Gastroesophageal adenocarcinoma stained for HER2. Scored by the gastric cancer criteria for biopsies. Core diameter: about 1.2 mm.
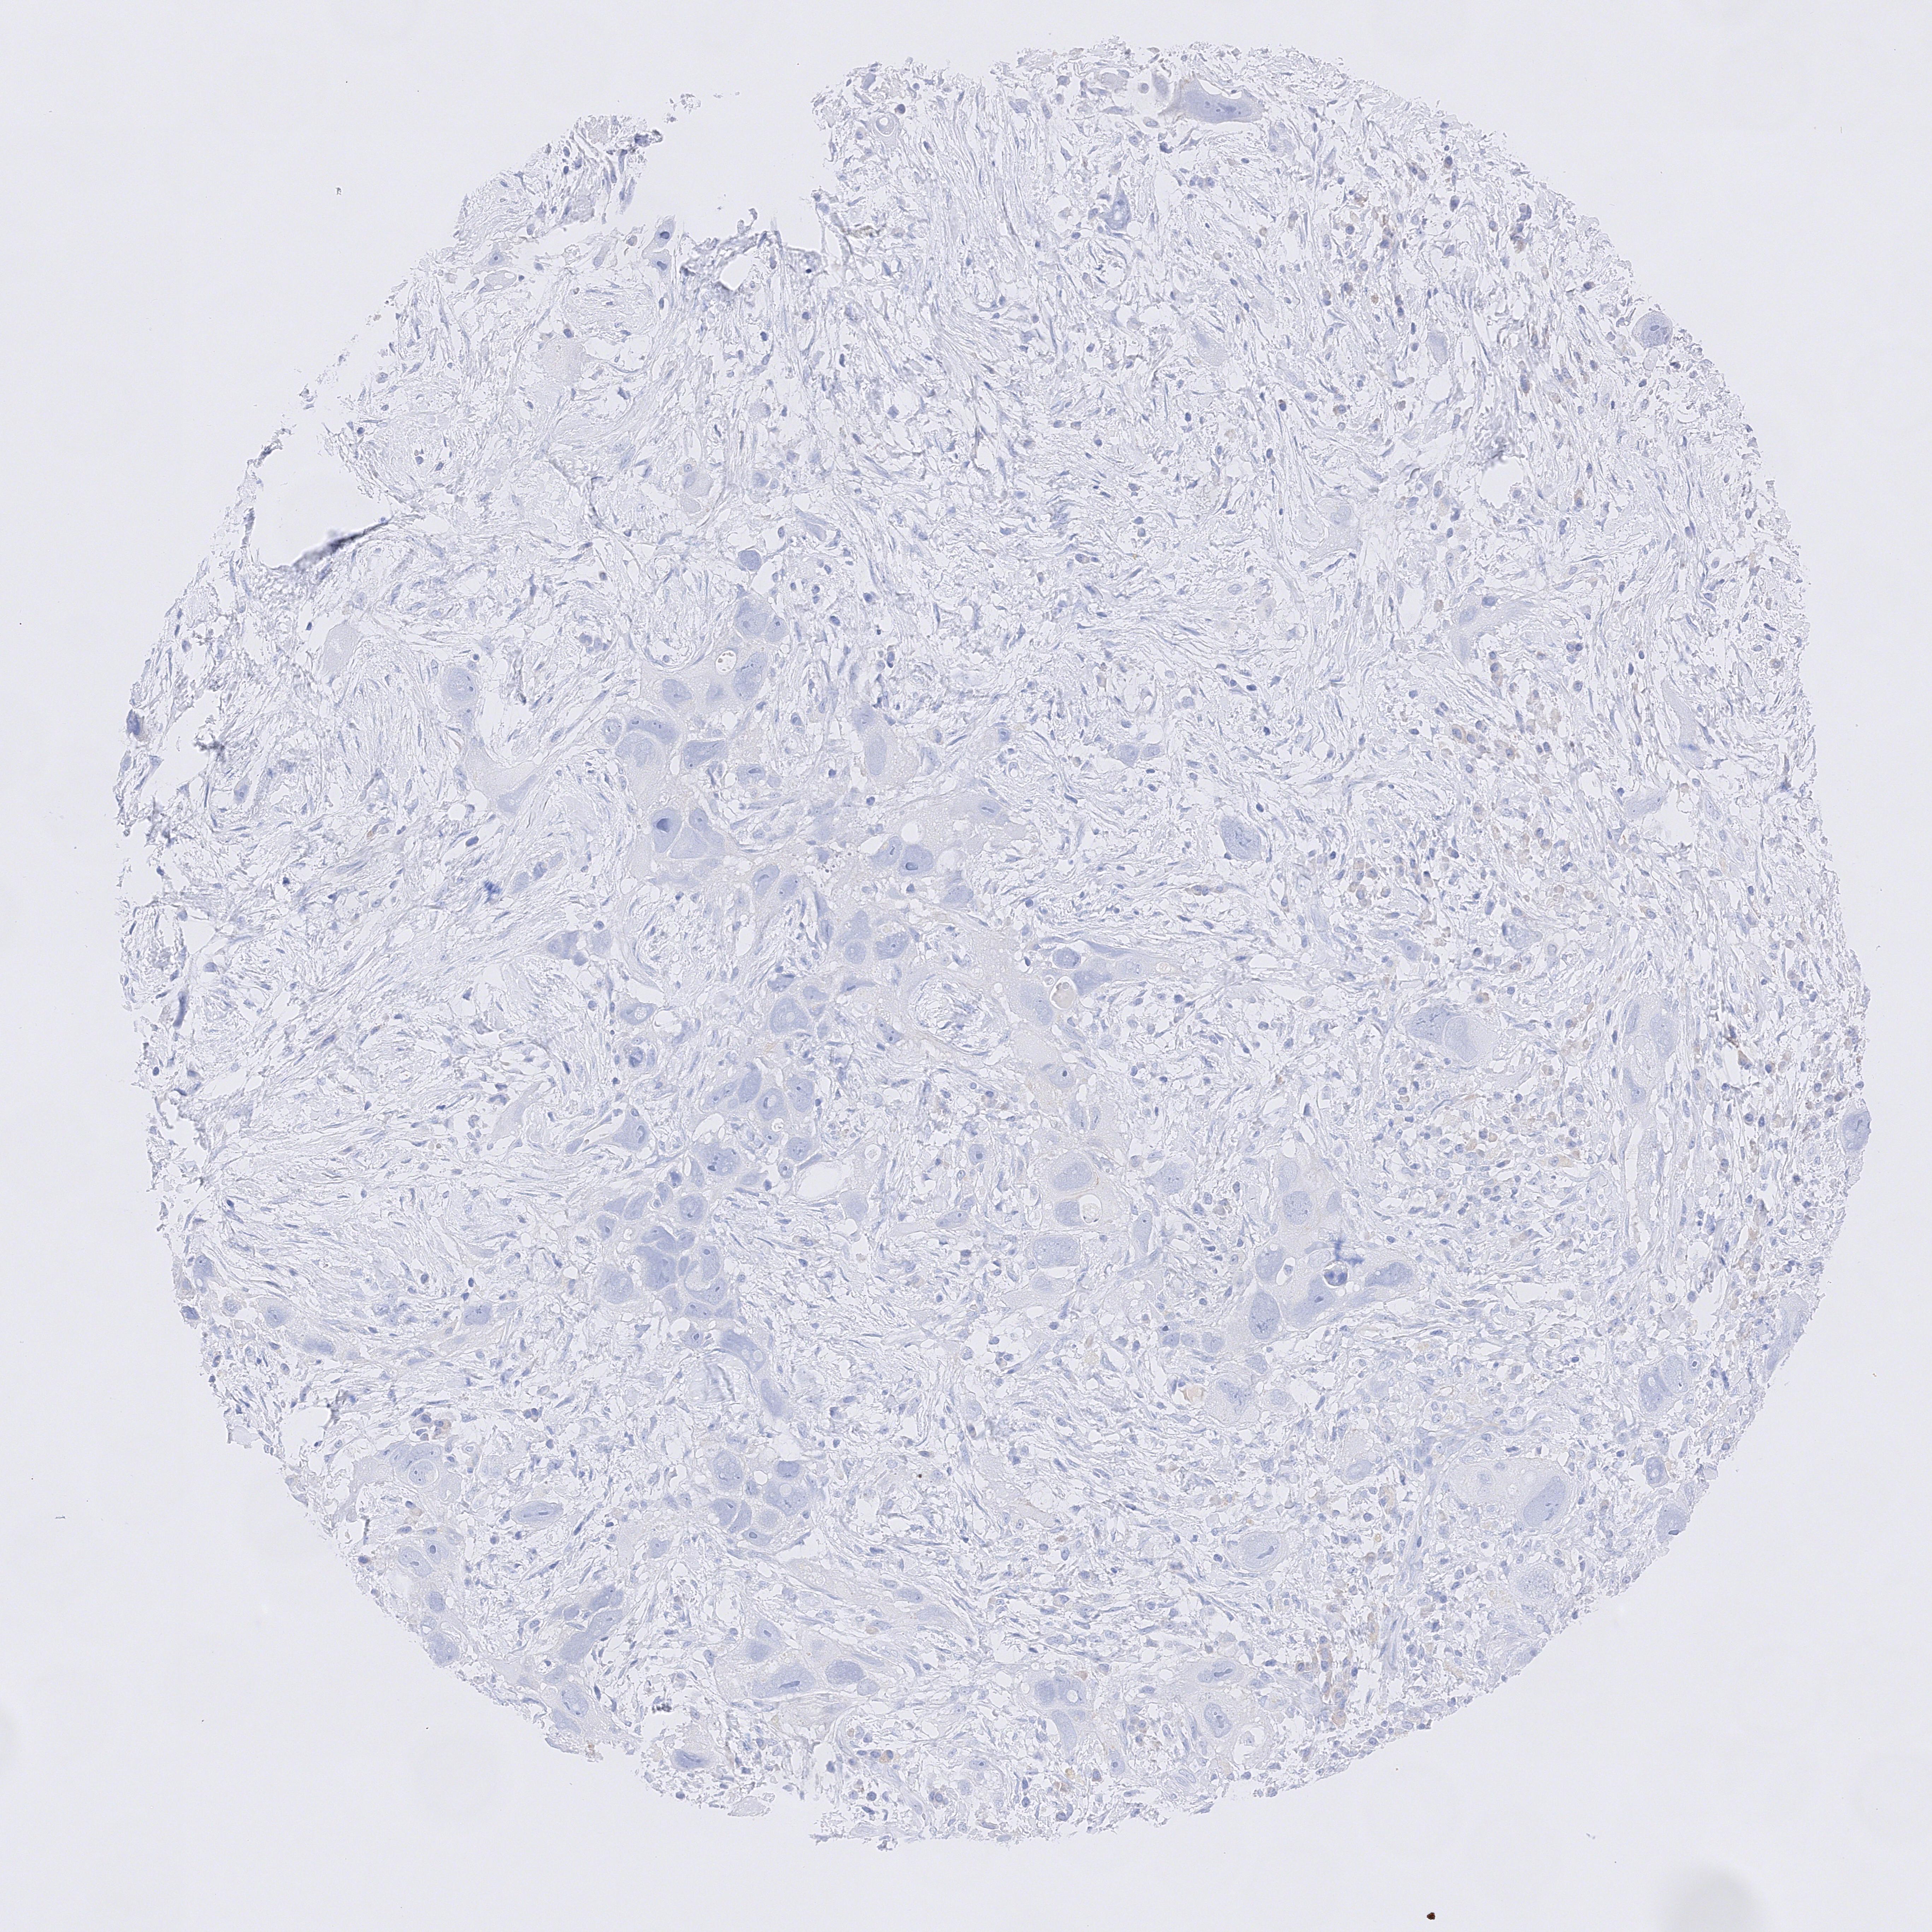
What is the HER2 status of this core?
HER2 status: negative.